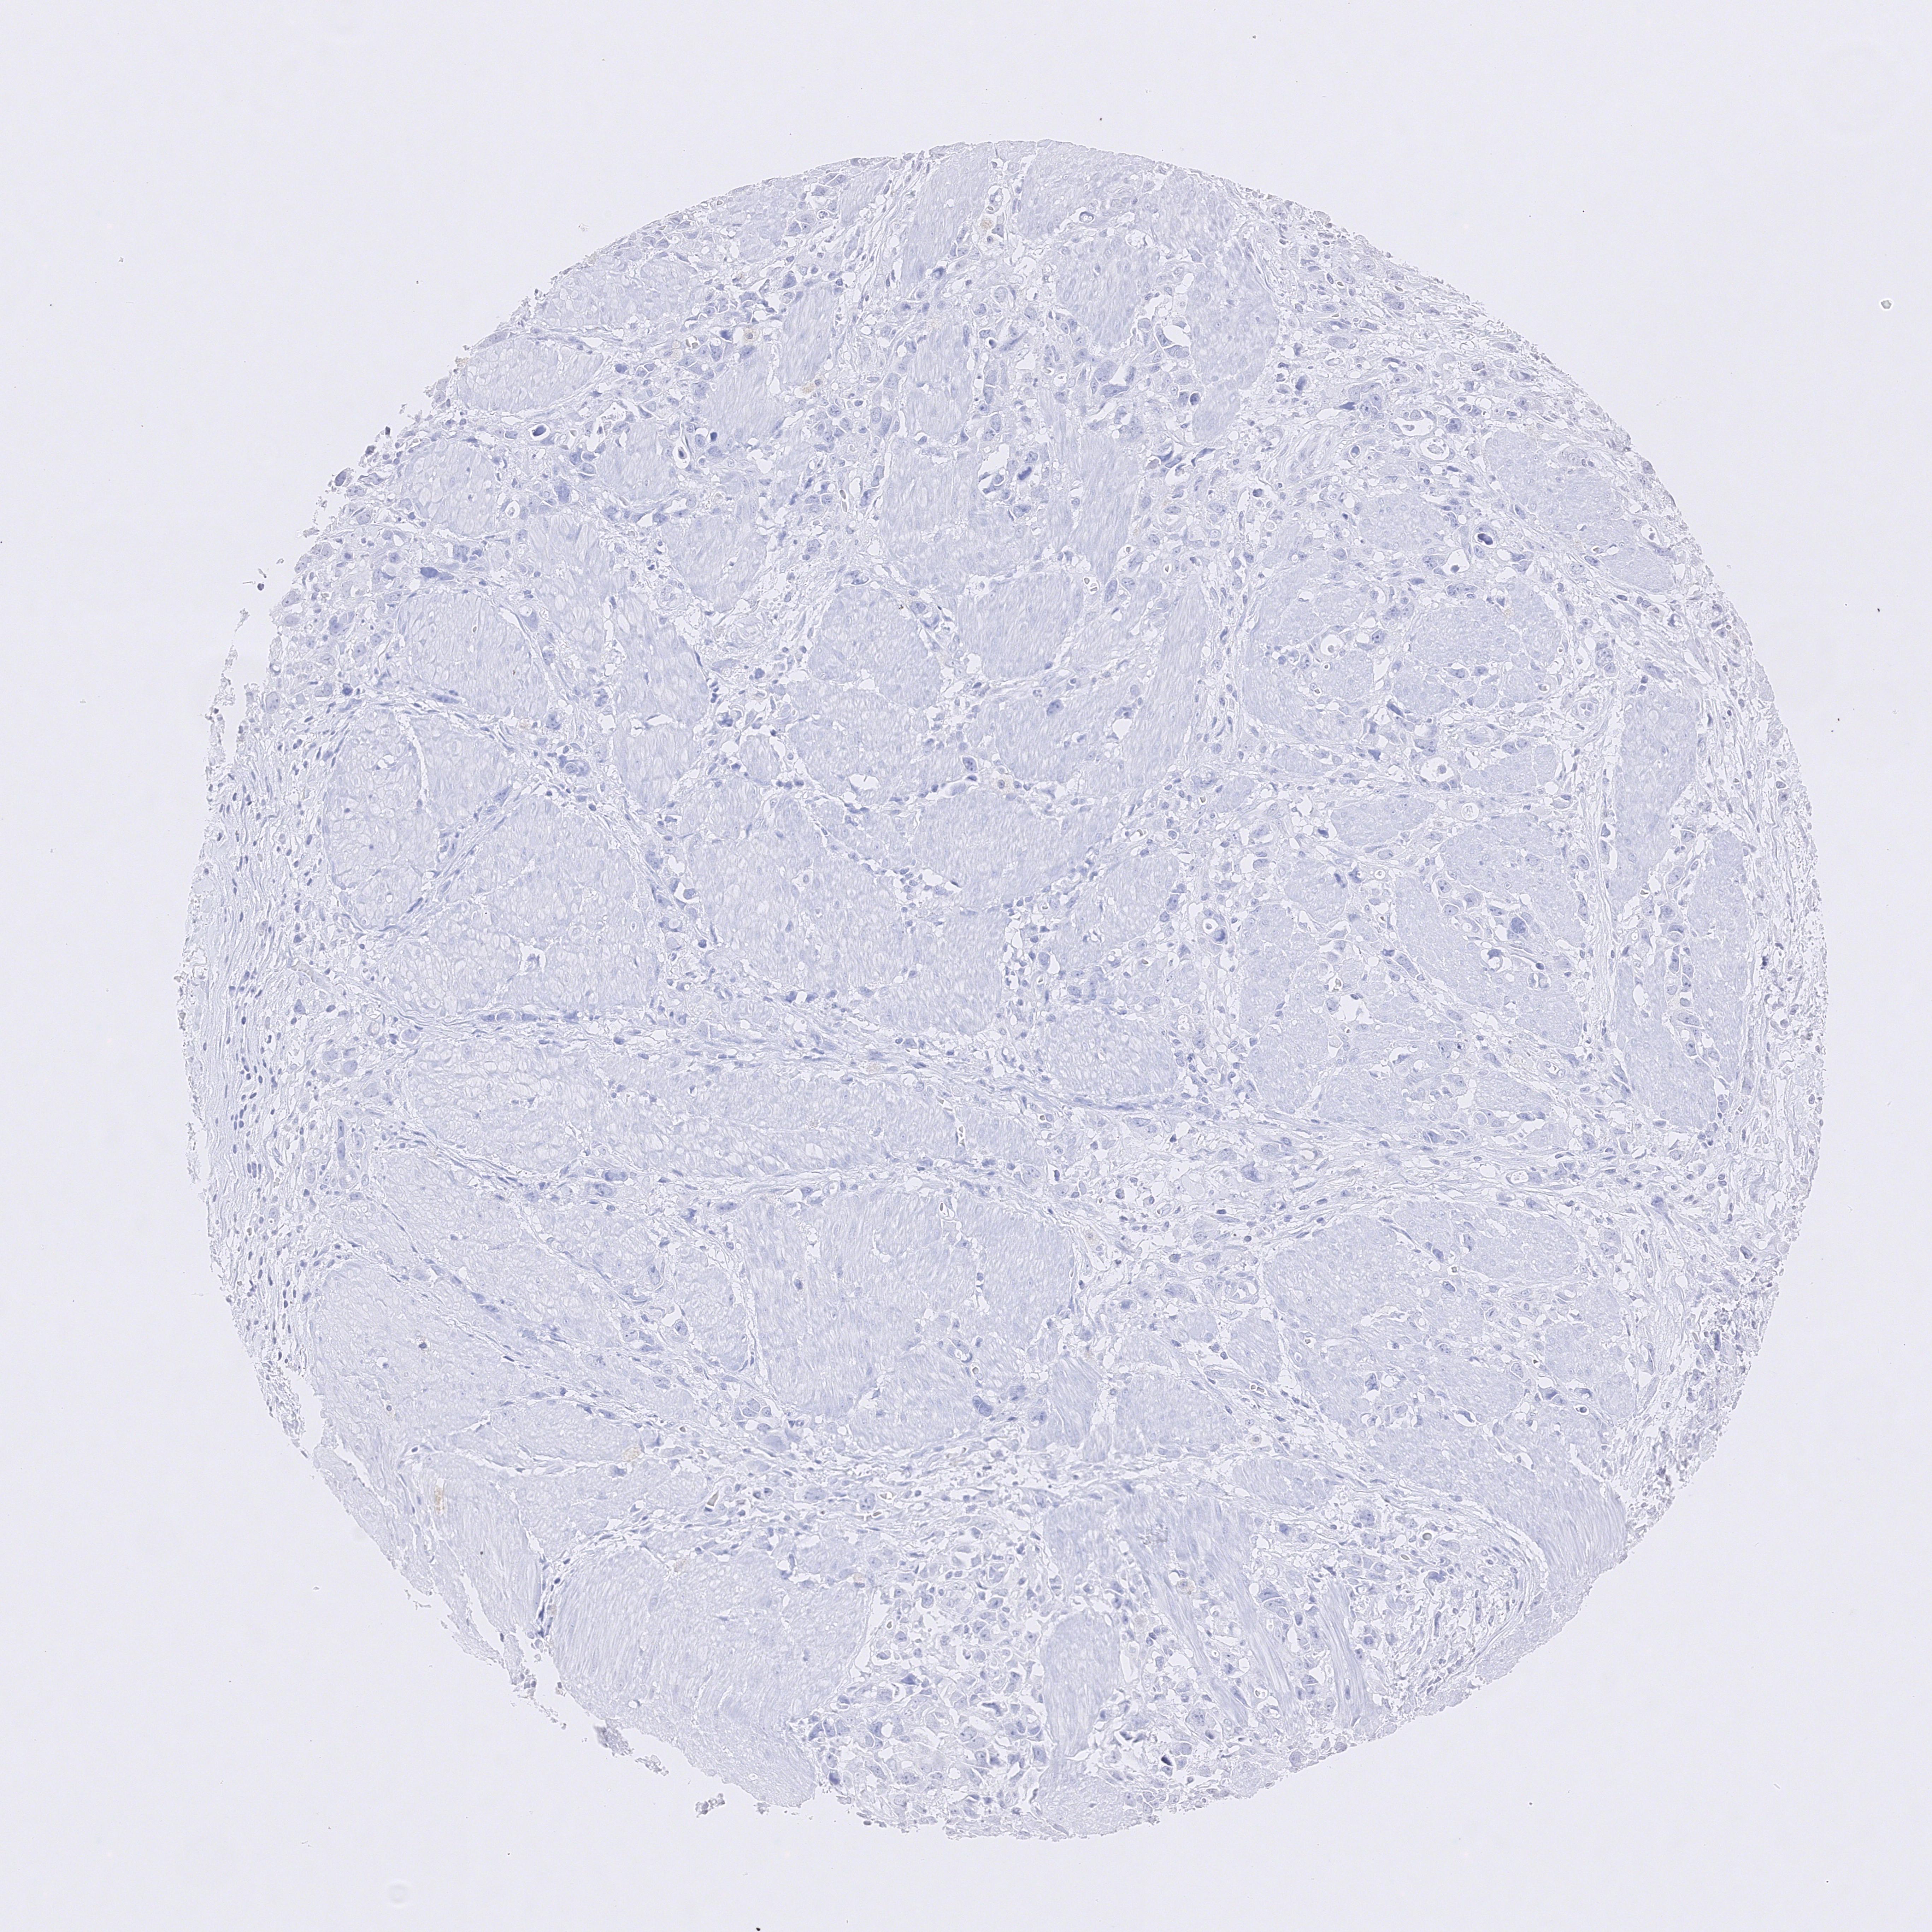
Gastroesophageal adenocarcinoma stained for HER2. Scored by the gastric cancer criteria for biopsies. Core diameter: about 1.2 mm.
IHC score 0, negative.